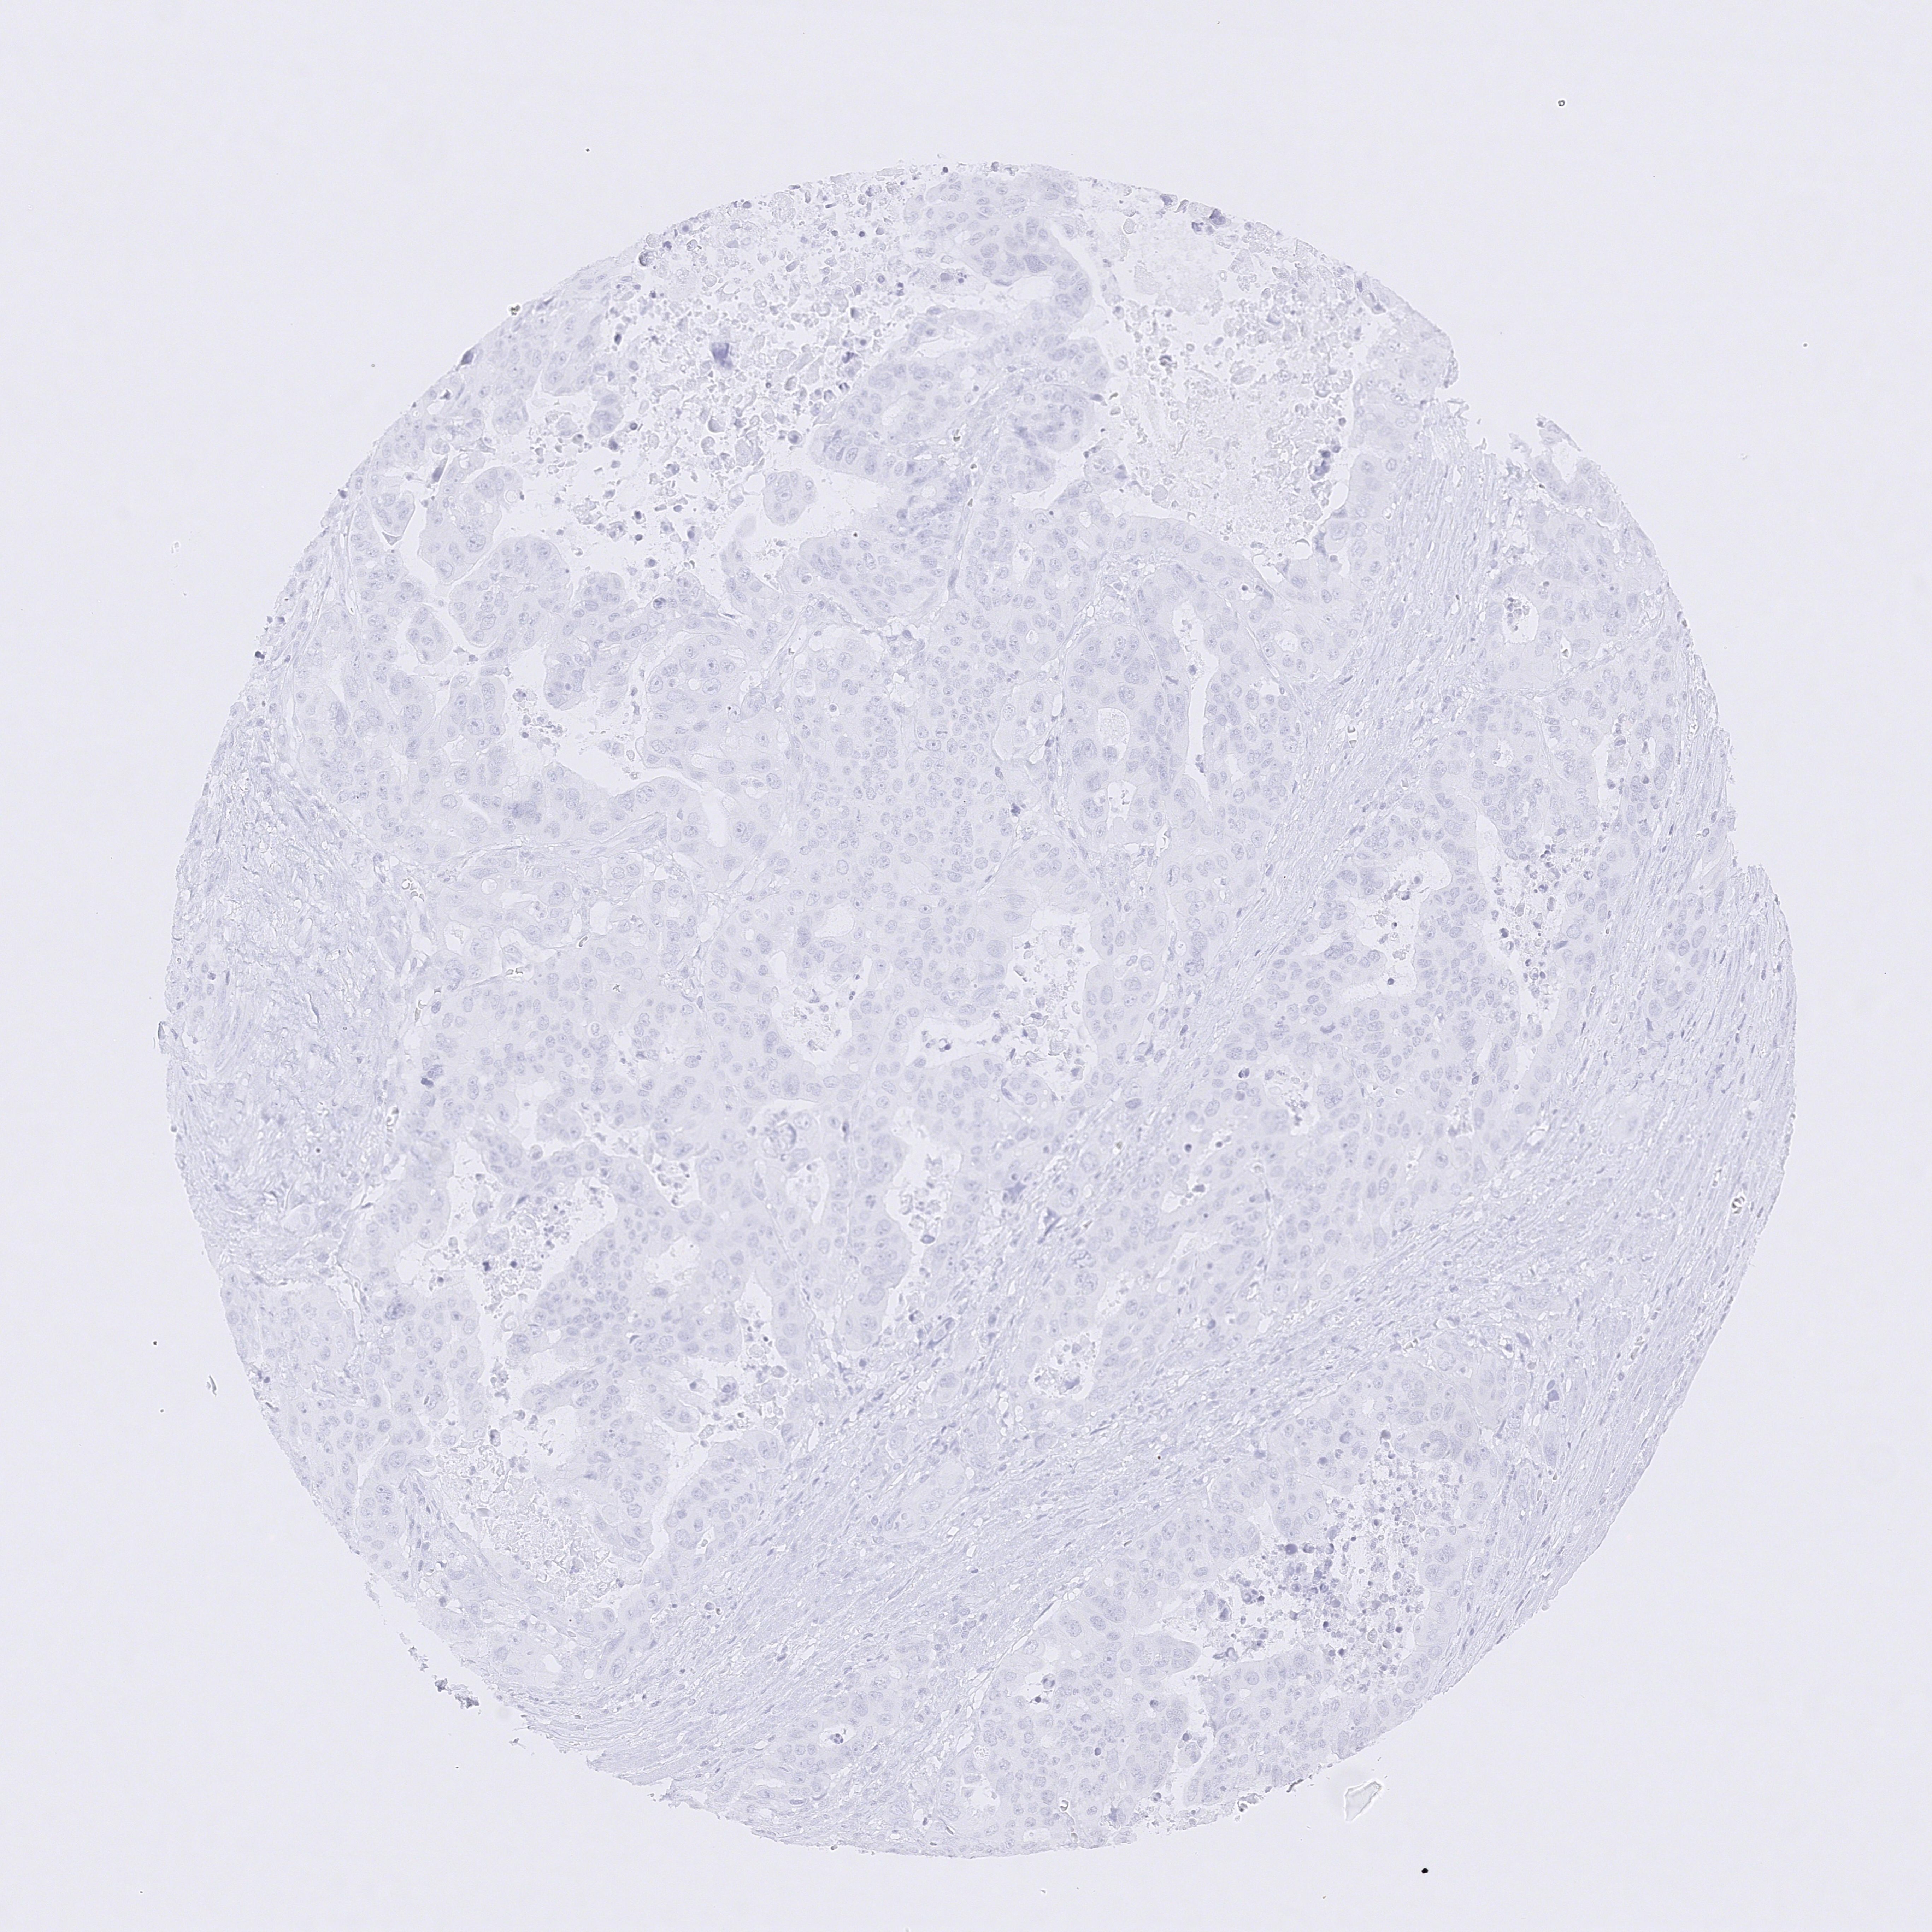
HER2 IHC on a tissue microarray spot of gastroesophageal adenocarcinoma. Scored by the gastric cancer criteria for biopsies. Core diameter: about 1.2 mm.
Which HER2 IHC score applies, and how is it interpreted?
HER2 IHC score 0, defined as no membrane staining, or staining in fewer than 5 tumor cells. The result is negative.